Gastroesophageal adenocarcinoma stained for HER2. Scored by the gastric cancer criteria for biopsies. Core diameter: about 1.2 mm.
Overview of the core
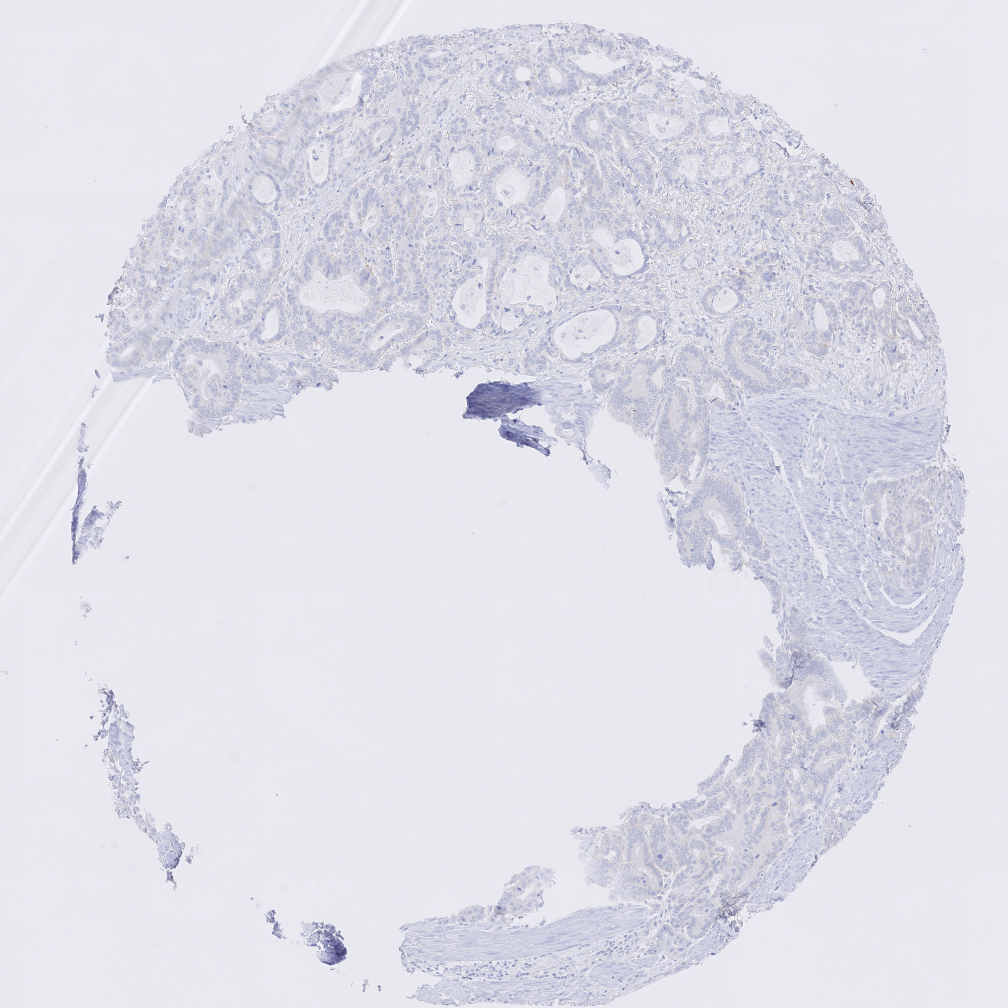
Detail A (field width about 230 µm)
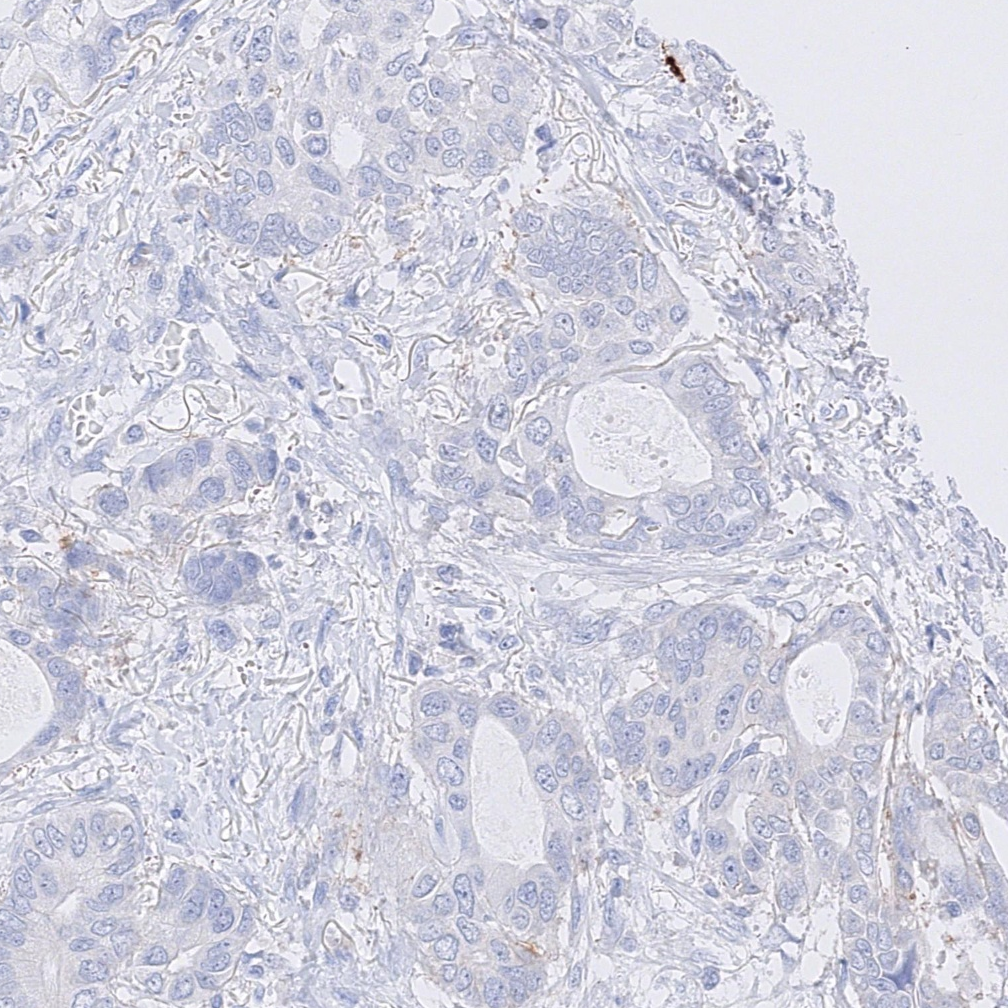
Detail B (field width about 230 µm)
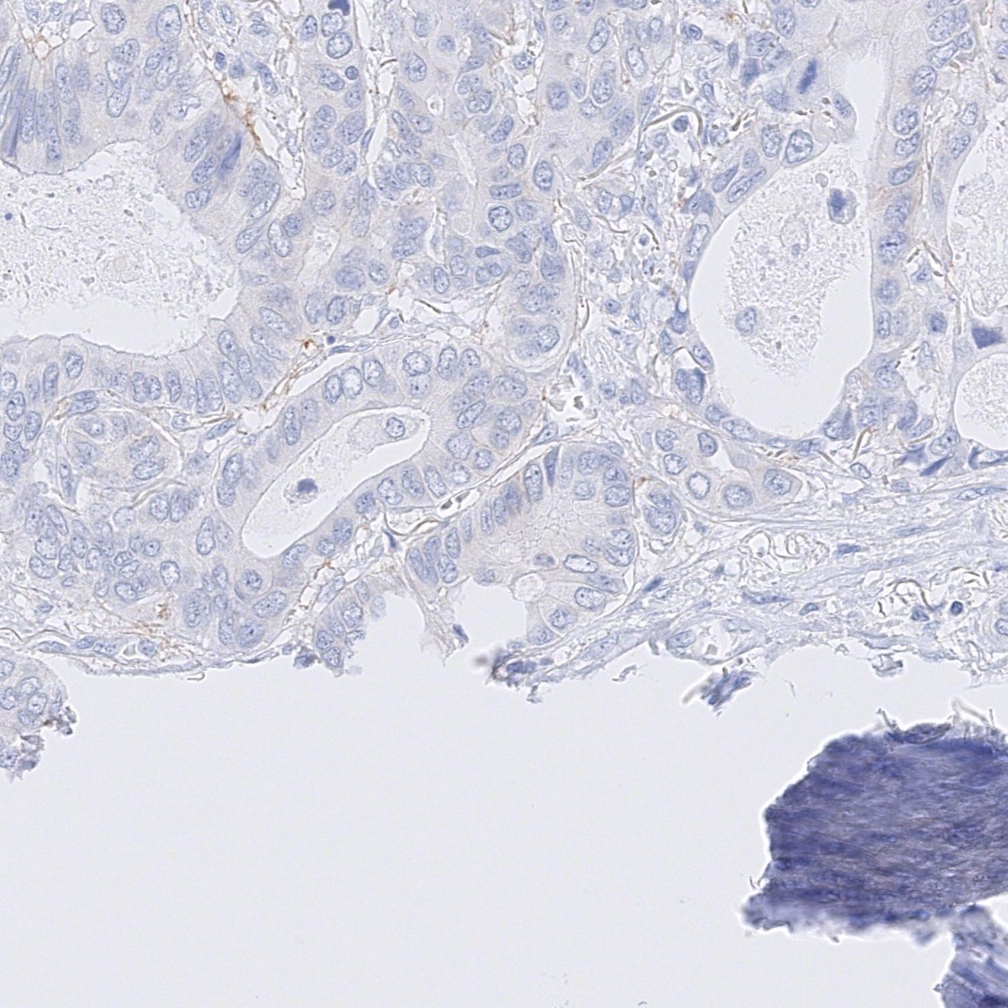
This core's HER2 status is negative.